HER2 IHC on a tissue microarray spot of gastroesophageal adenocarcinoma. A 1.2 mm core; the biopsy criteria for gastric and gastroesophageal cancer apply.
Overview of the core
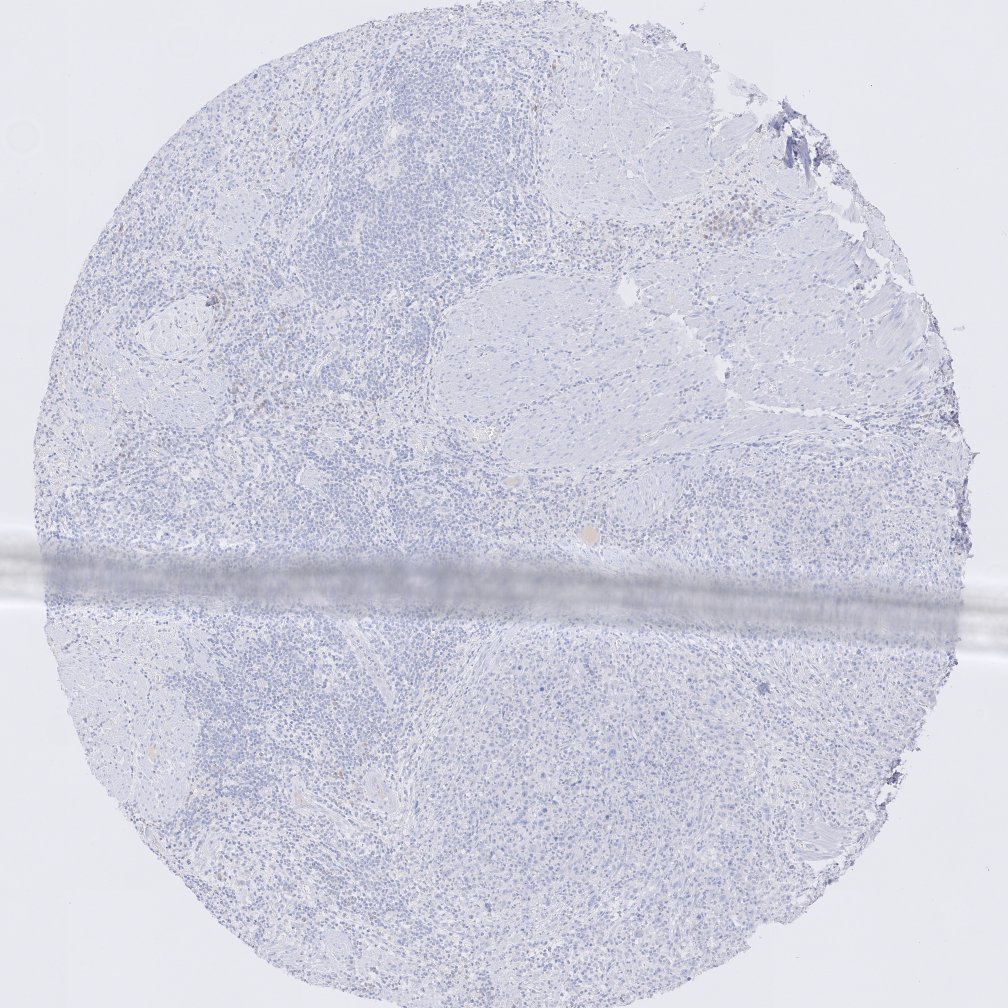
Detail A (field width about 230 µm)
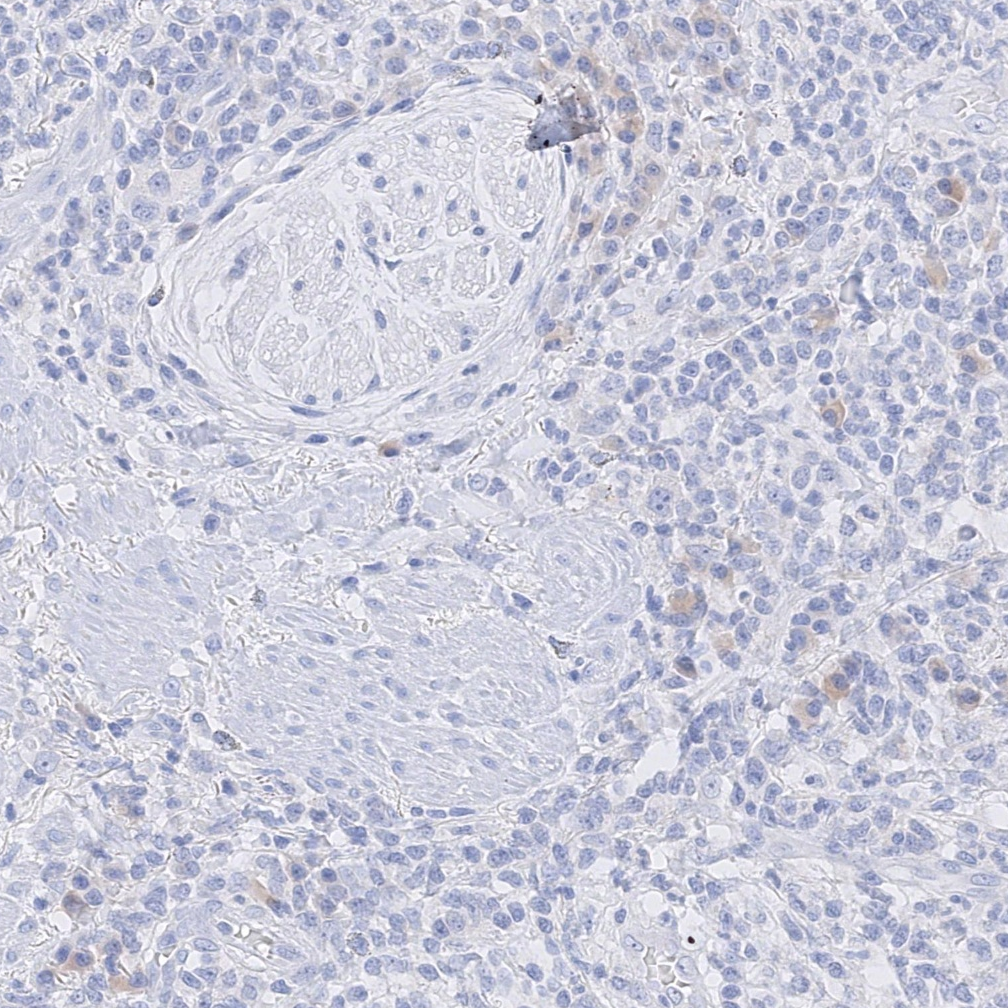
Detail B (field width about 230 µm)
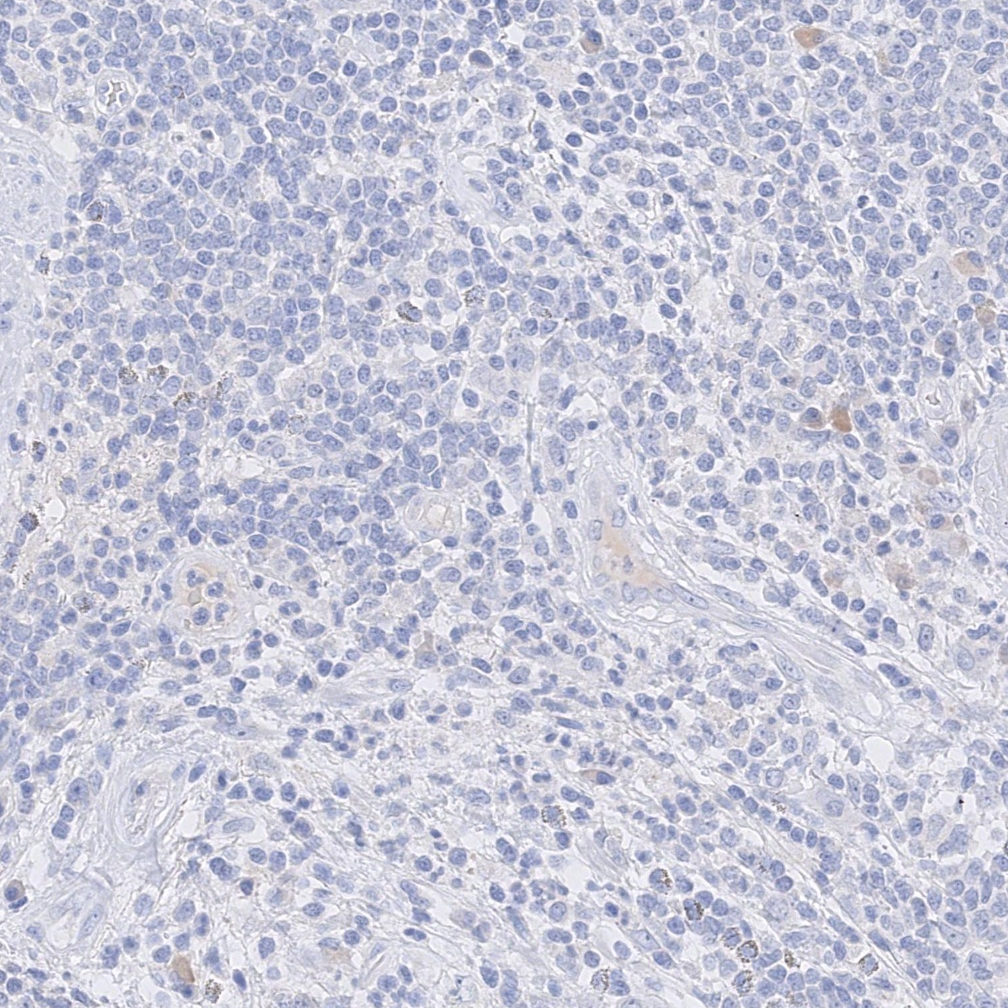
This core's HER2 status is negative.